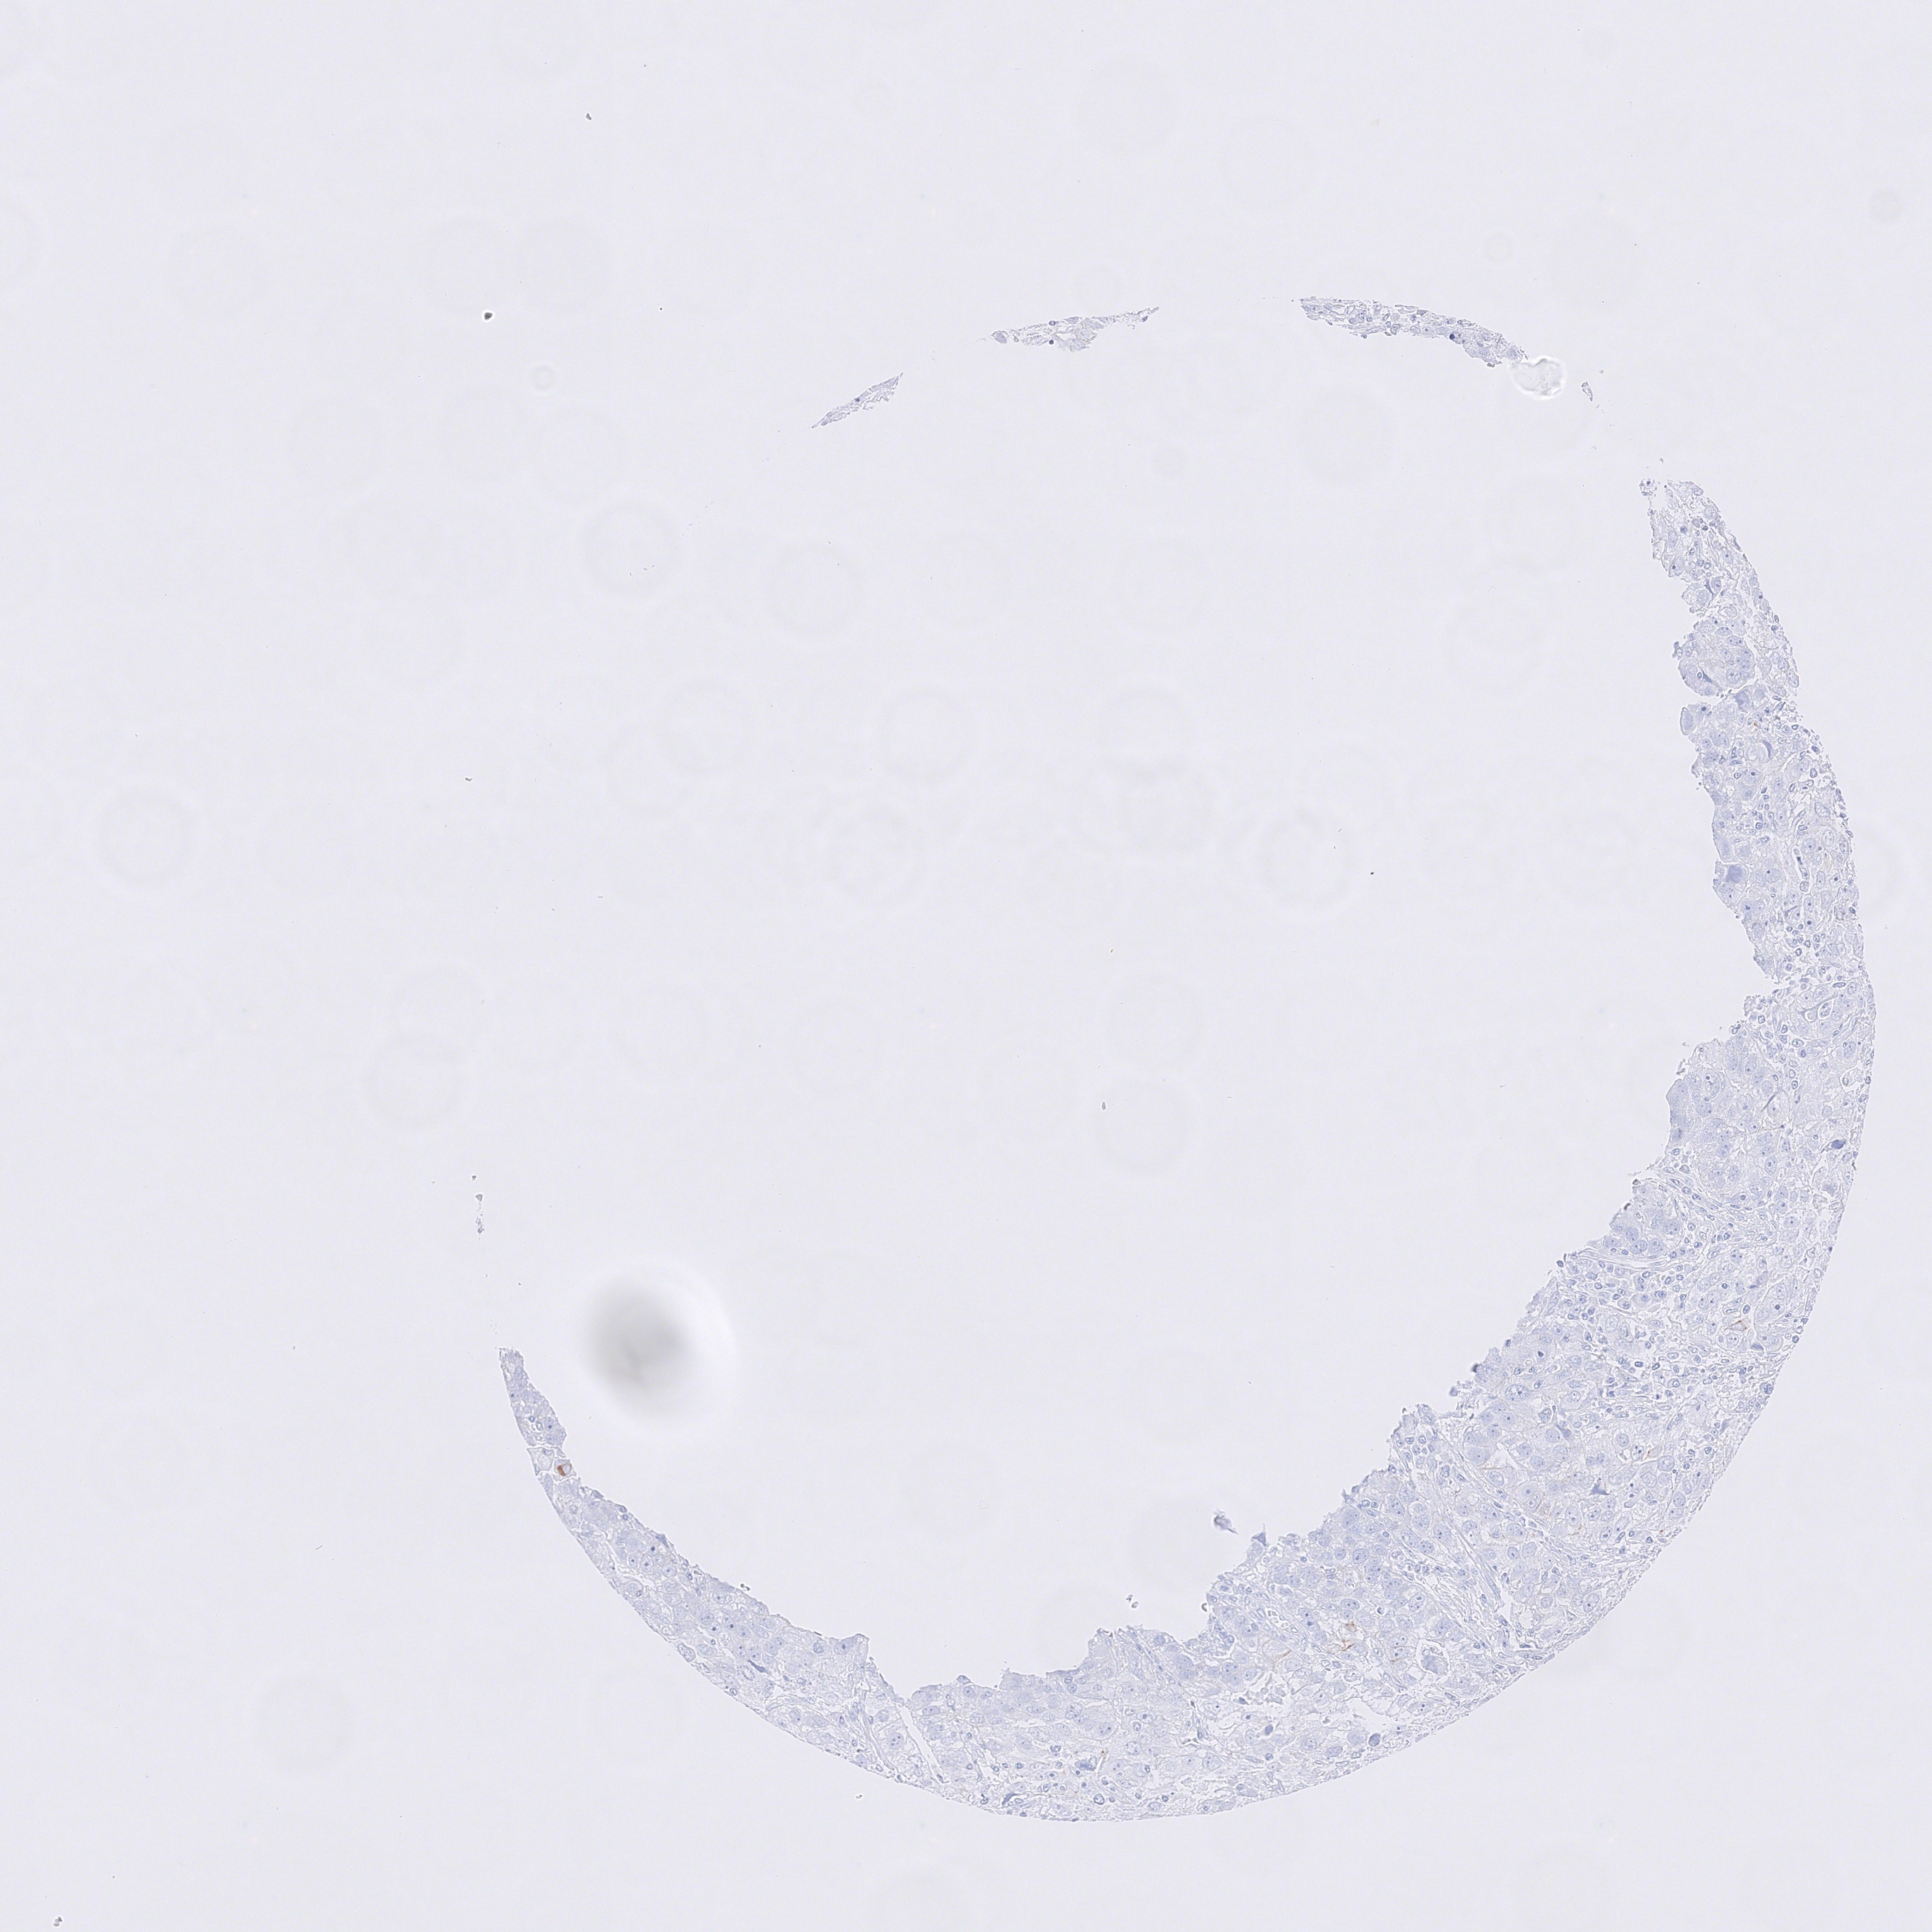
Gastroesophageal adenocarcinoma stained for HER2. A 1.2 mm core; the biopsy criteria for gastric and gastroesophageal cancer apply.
IHC score: 1+ (negative).